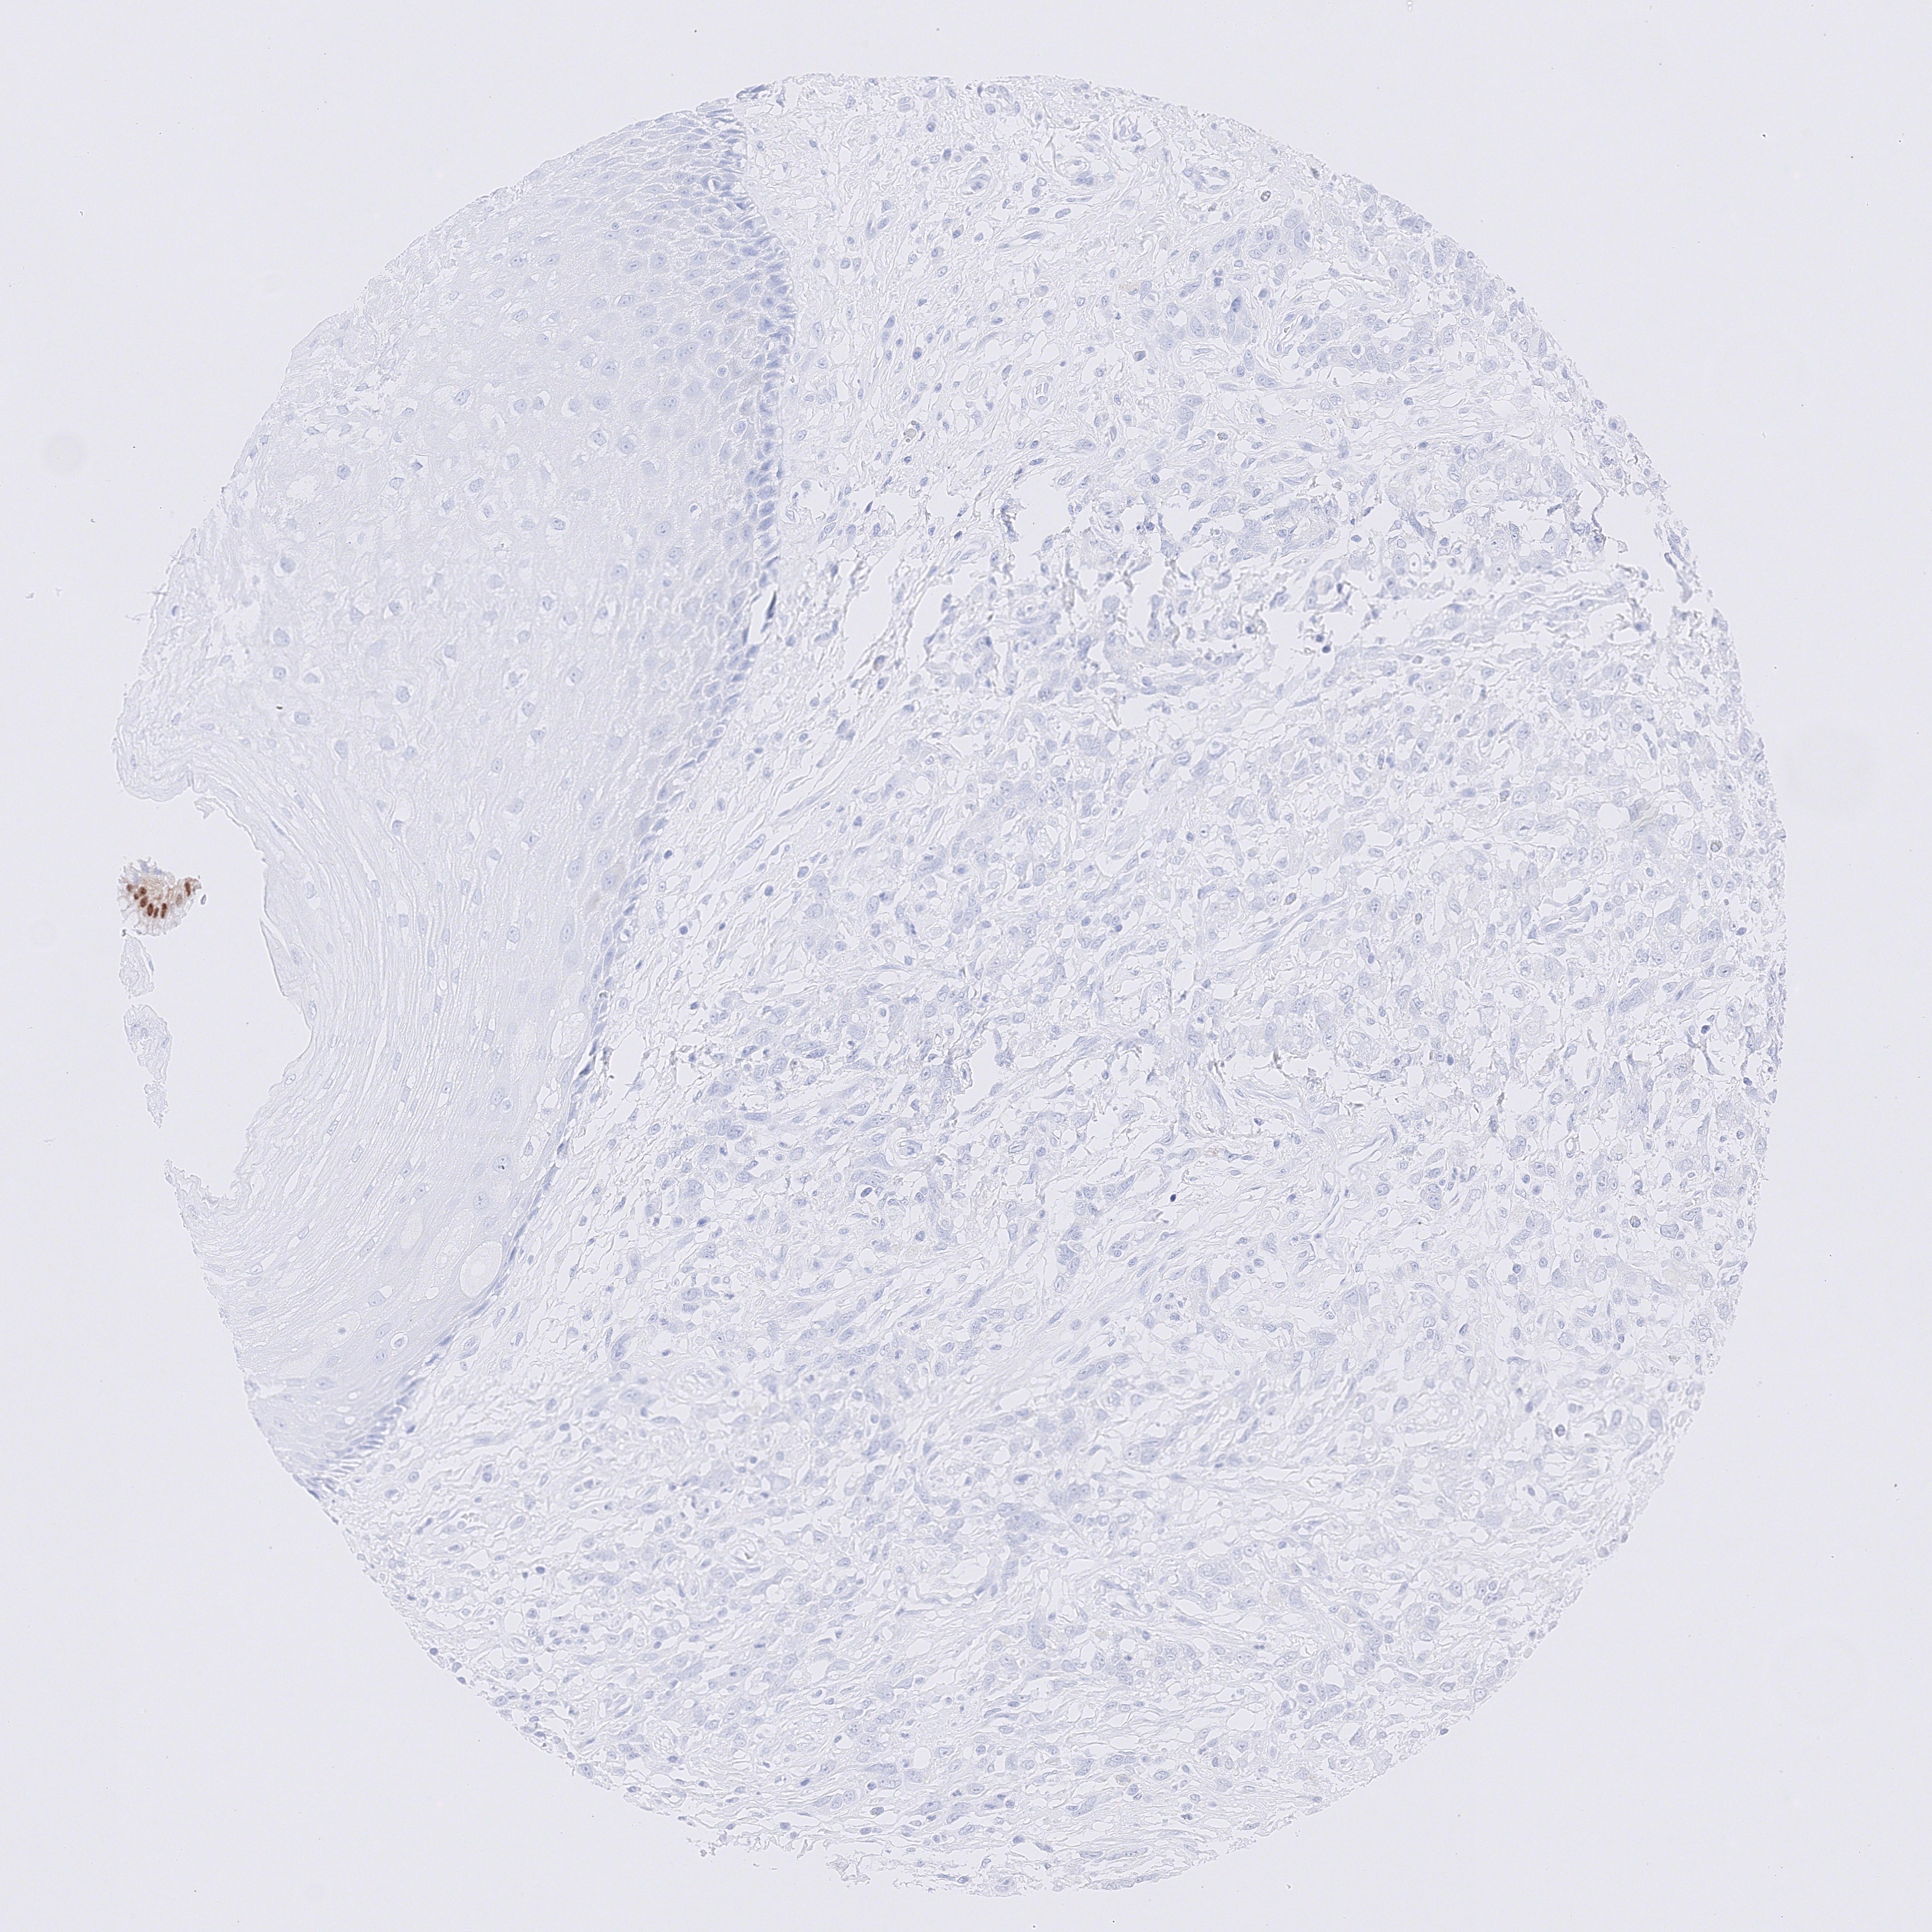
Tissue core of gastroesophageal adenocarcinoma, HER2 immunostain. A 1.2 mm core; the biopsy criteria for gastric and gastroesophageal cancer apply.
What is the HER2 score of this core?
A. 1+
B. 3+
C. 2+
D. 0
D. 0